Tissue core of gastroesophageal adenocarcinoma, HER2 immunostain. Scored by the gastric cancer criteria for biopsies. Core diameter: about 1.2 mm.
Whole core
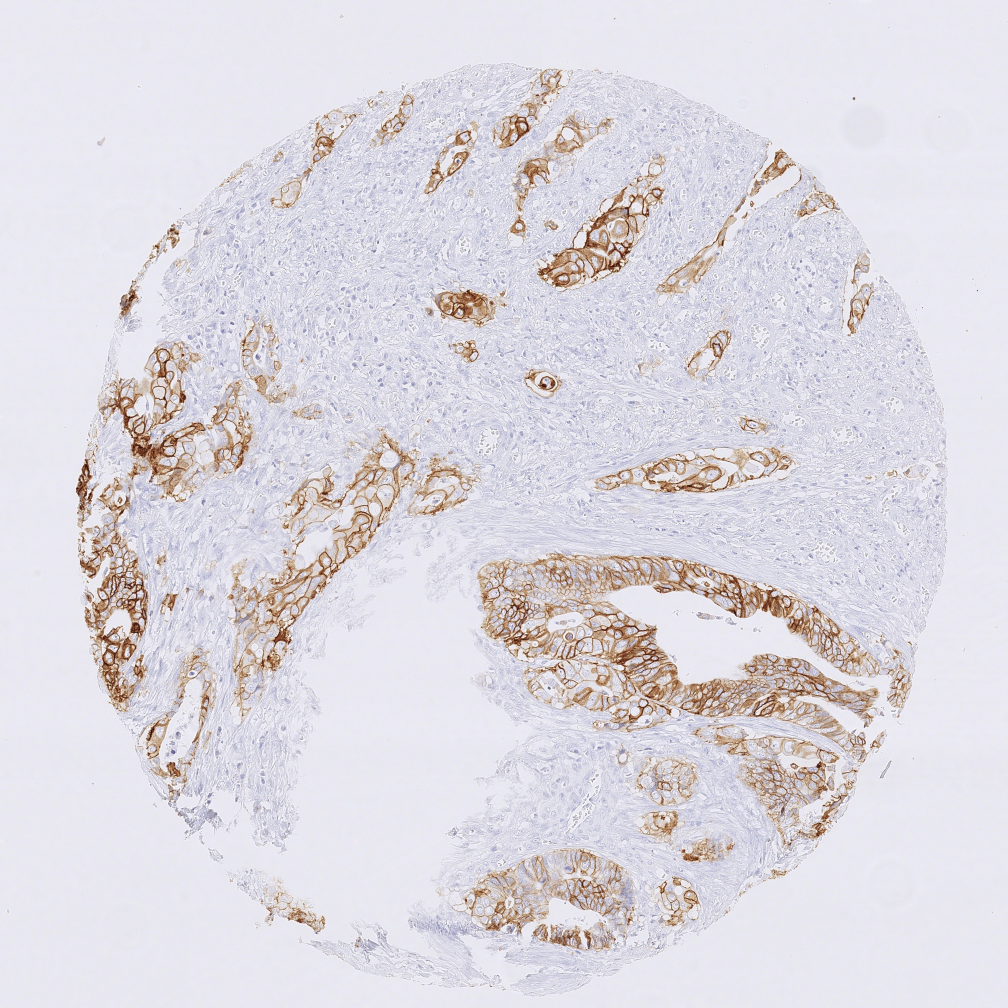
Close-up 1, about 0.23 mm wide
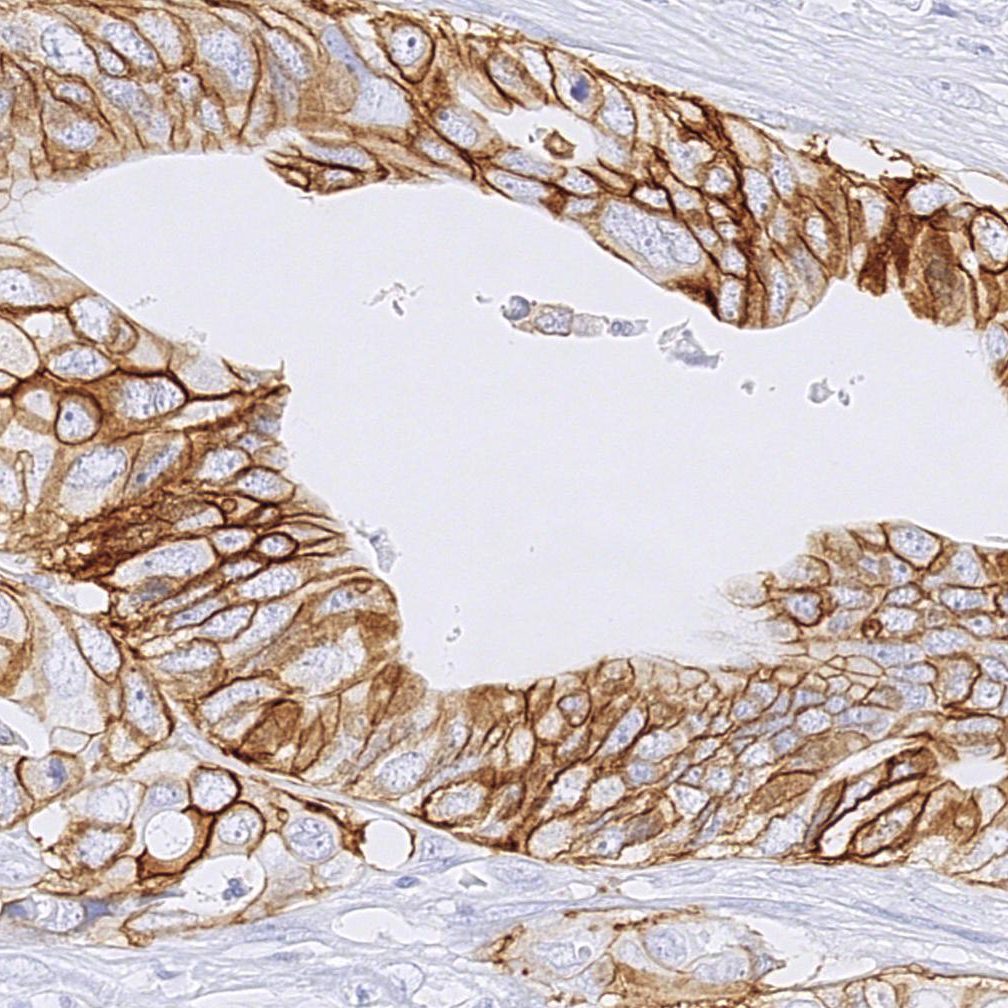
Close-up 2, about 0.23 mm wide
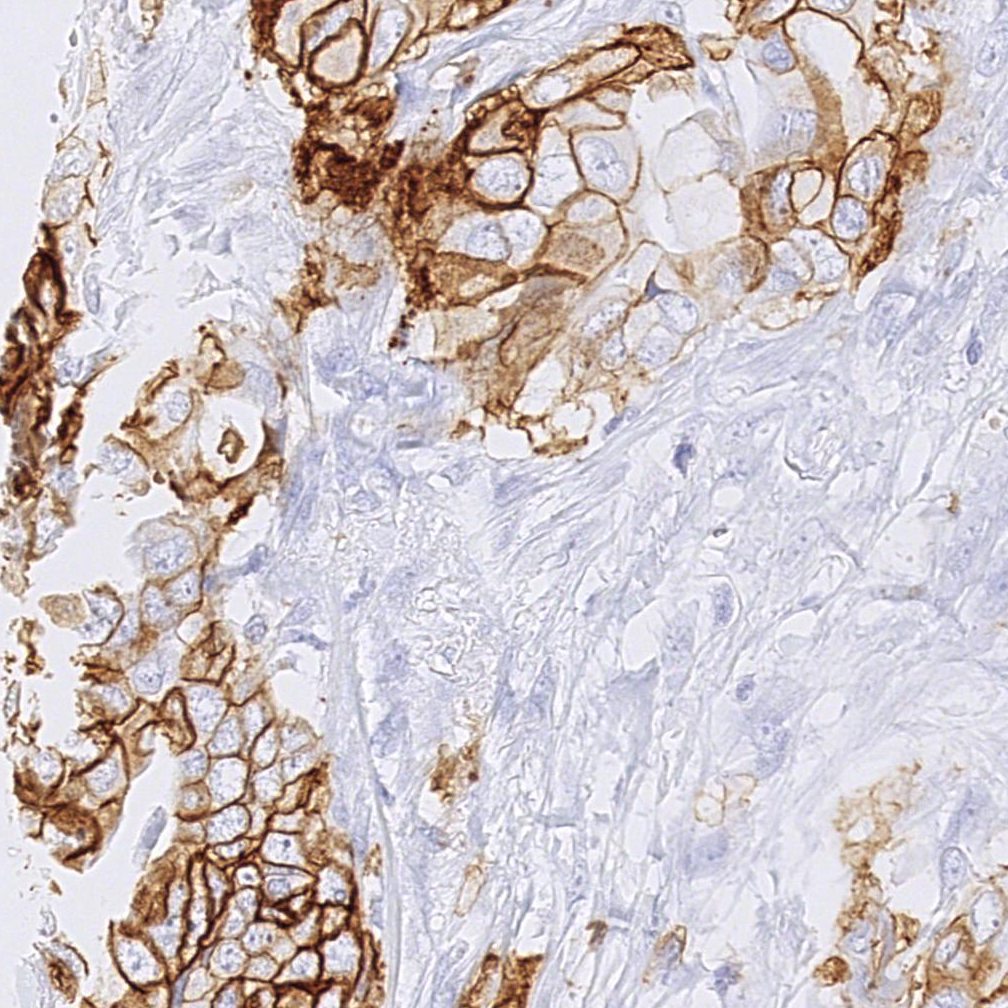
{"her2_ihc_score": "3+", "interpretation": "positive"}